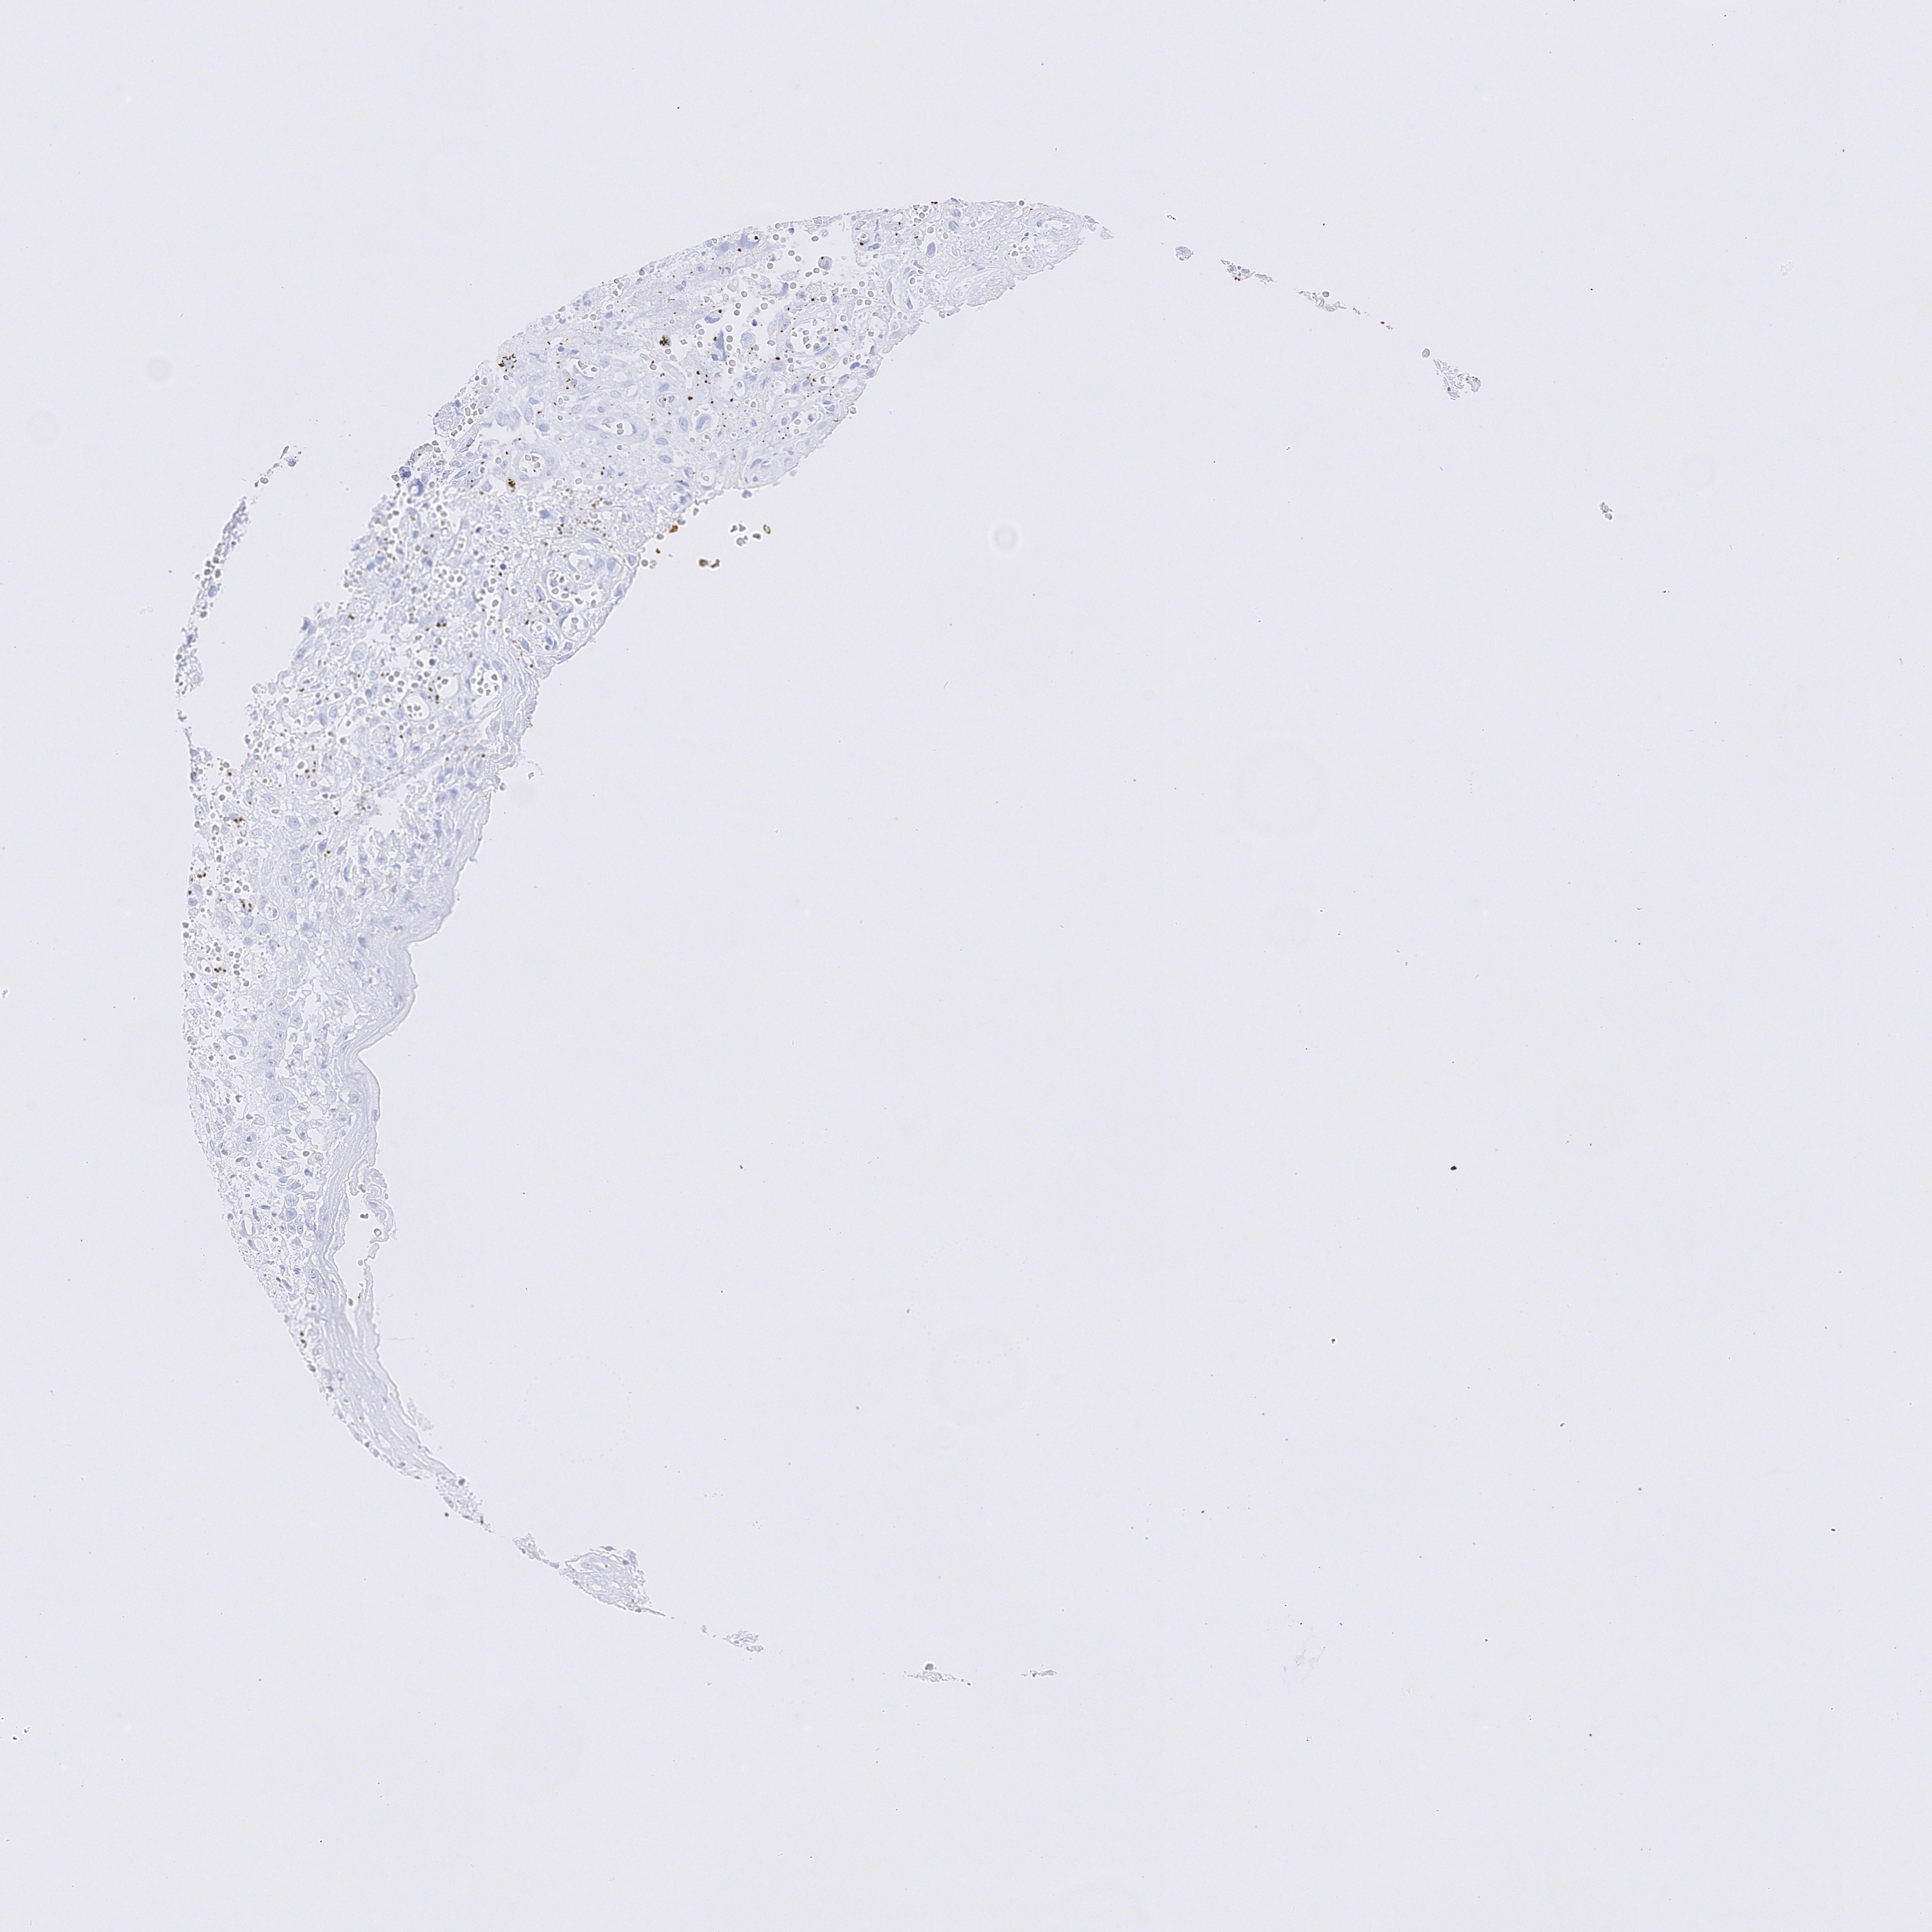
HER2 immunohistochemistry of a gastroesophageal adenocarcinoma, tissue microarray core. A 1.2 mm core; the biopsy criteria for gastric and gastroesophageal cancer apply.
HER2 score 0, negative.